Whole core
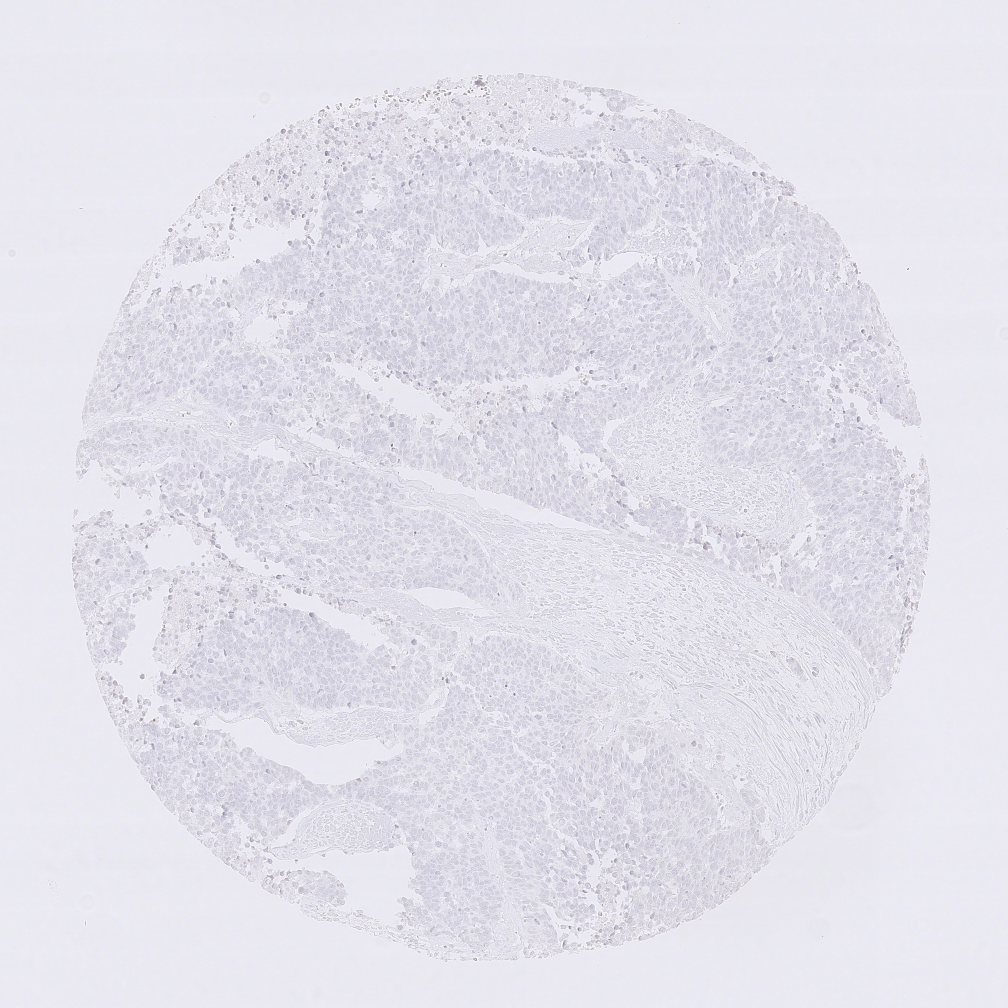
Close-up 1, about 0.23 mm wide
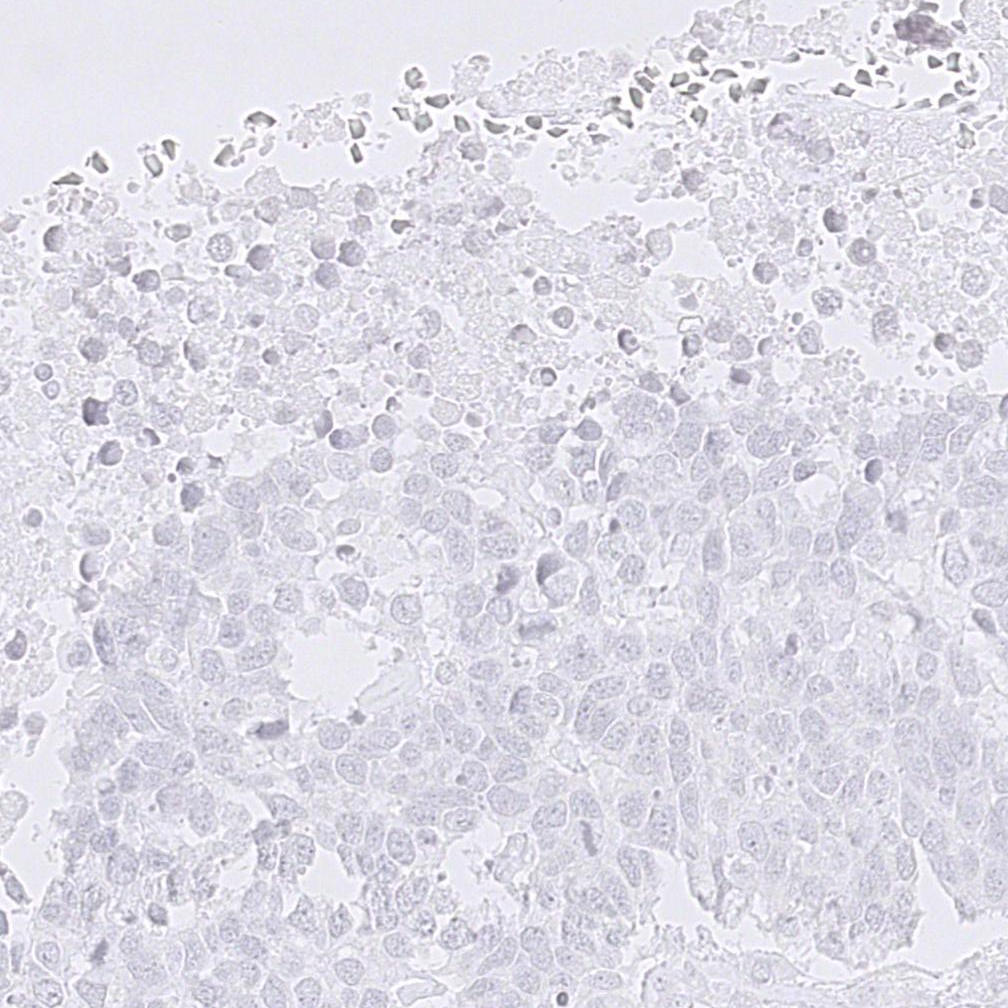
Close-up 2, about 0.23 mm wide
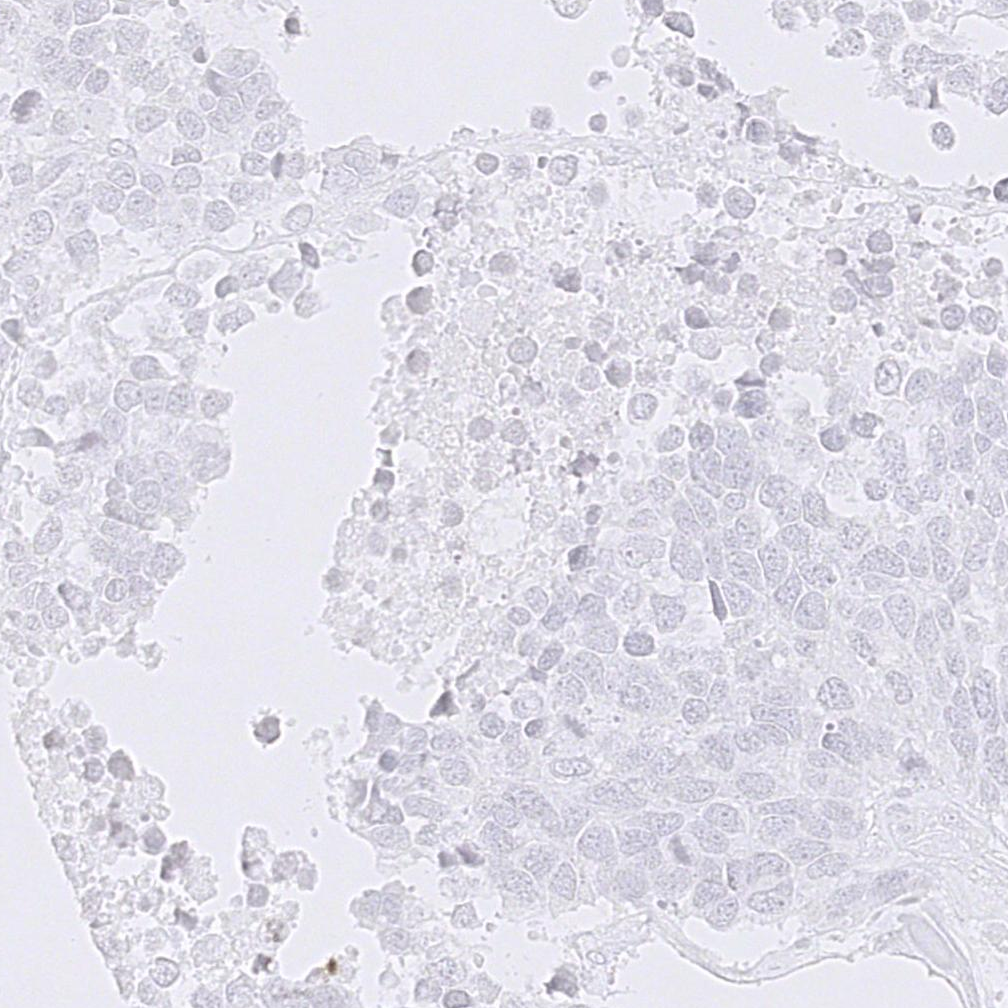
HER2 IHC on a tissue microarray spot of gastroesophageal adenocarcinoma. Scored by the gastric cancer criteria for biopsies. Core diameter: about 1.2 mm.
HER2 IHC score: 0
Interpretation: negative